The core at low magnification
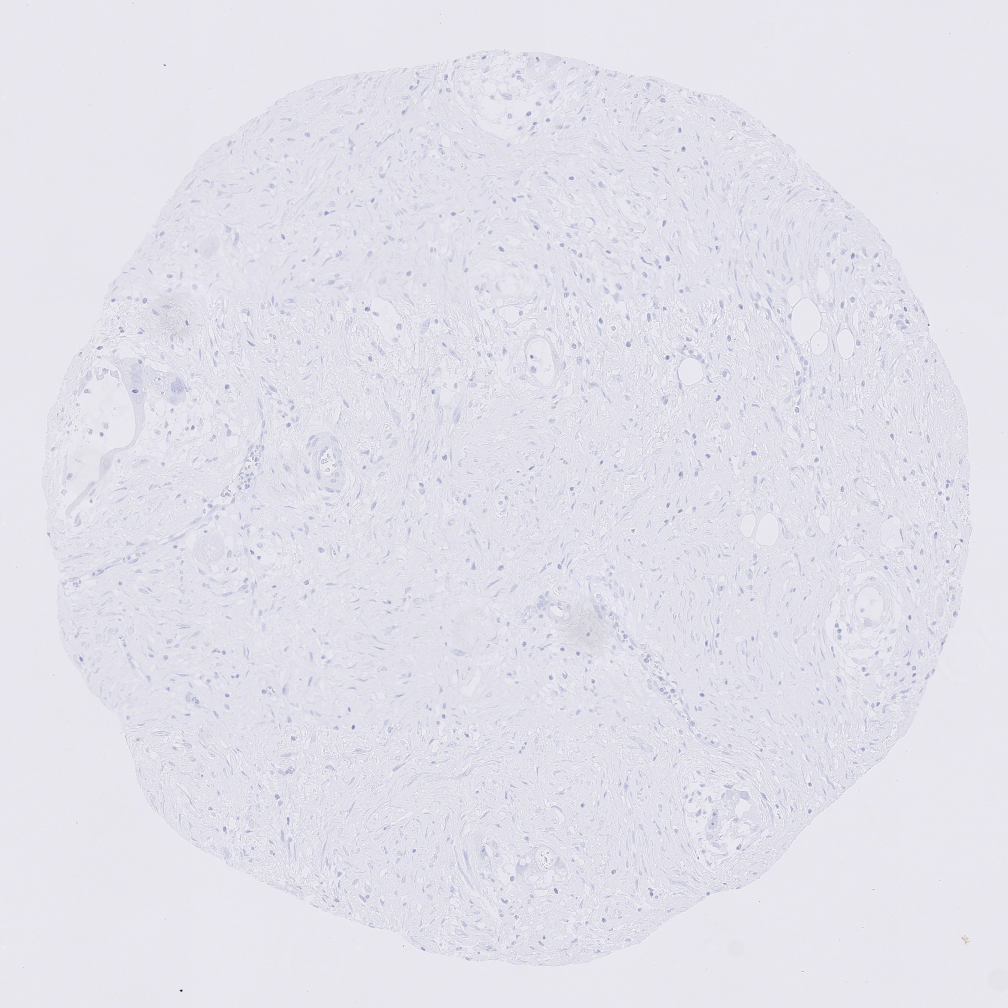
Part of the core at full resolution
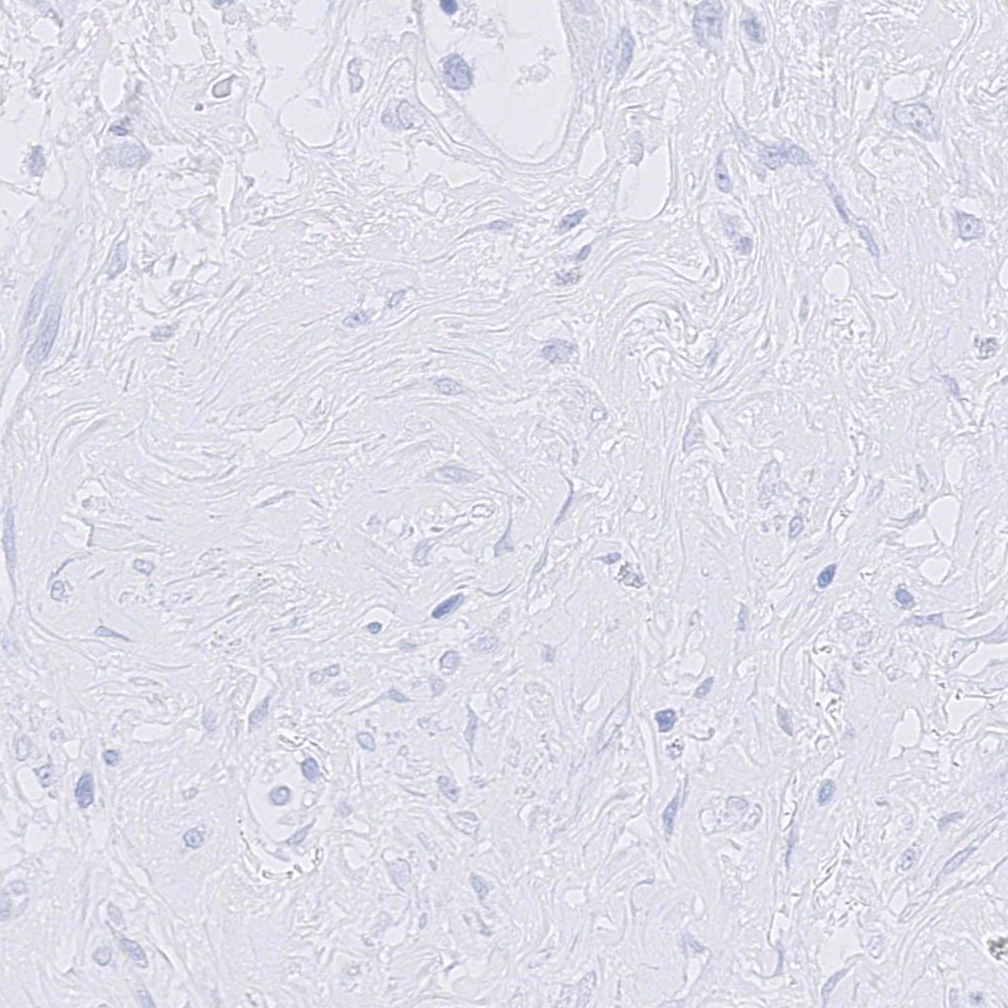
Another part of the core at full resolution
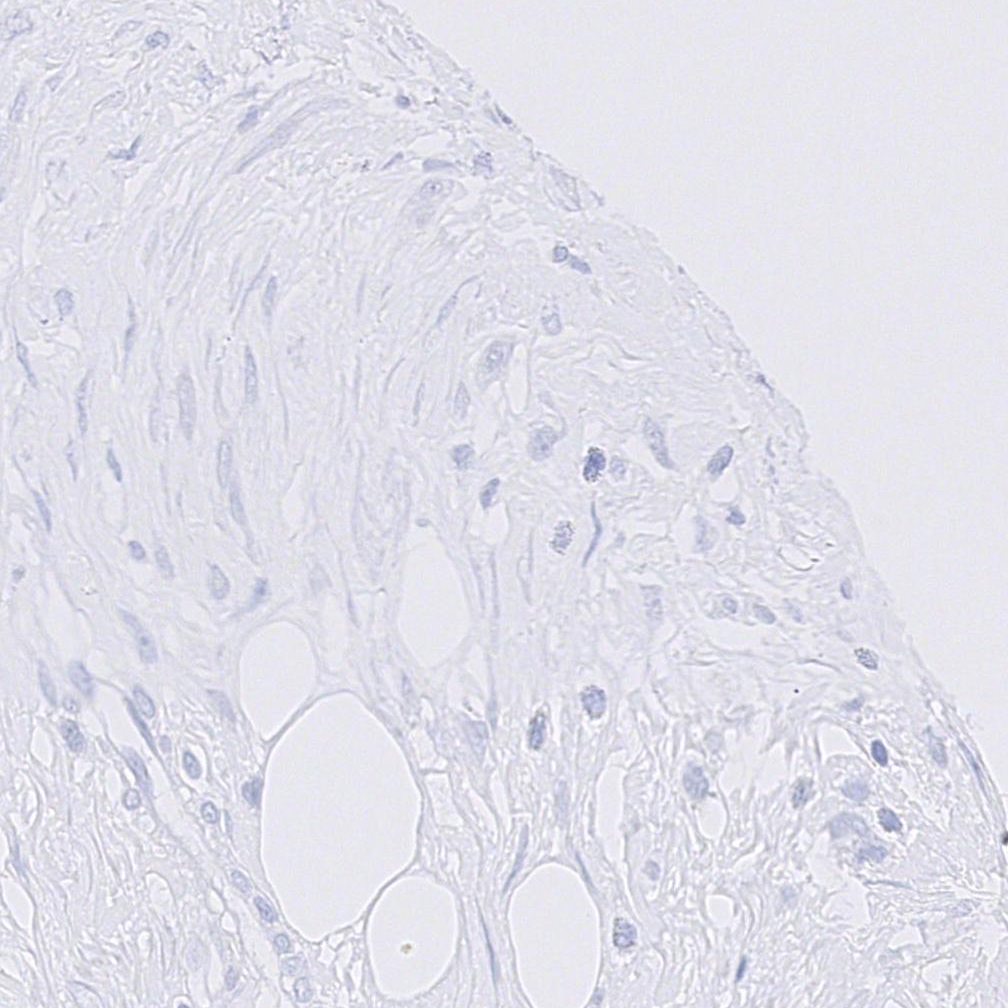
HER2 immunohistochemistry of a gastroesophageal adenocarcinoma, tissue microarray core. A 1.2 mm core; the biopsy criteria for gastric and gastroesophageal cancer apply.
HER2 IHC score: 0
Interpretation: negative